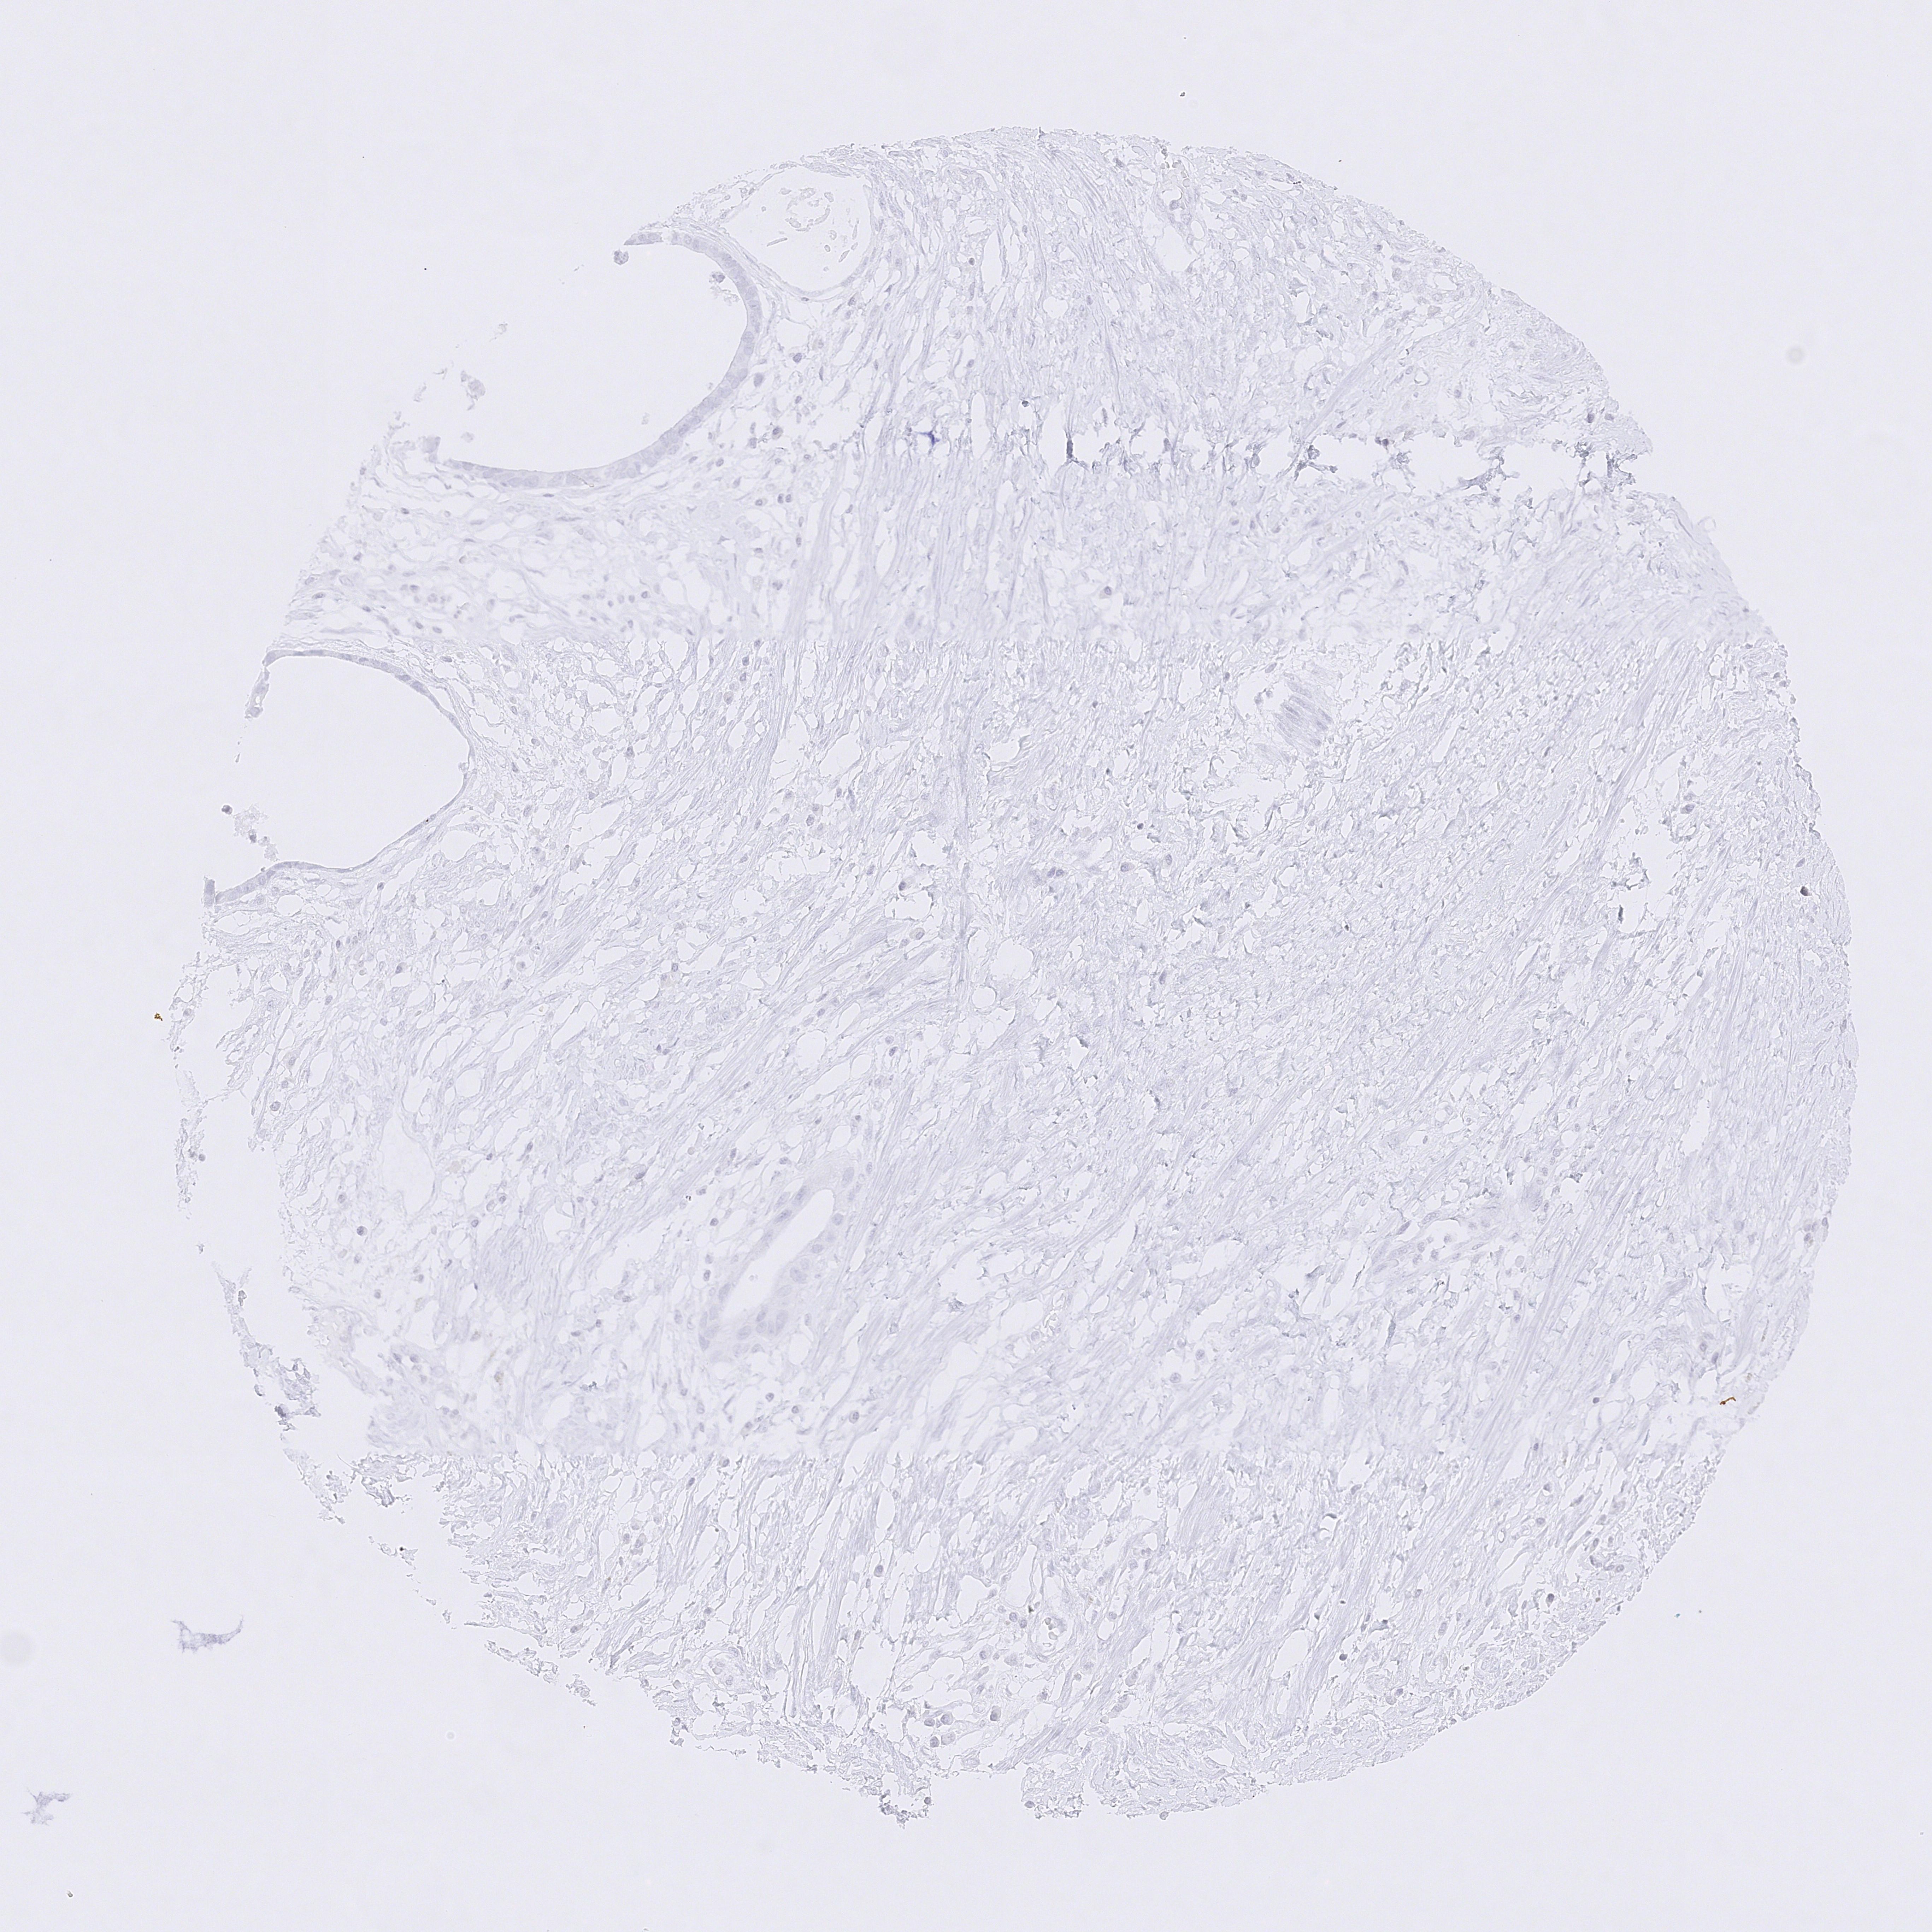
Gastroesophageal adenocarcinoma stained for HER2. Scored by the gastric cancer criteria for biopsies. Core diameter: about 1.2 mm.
Negative for HER2 by immunohistochemistry (score 0).